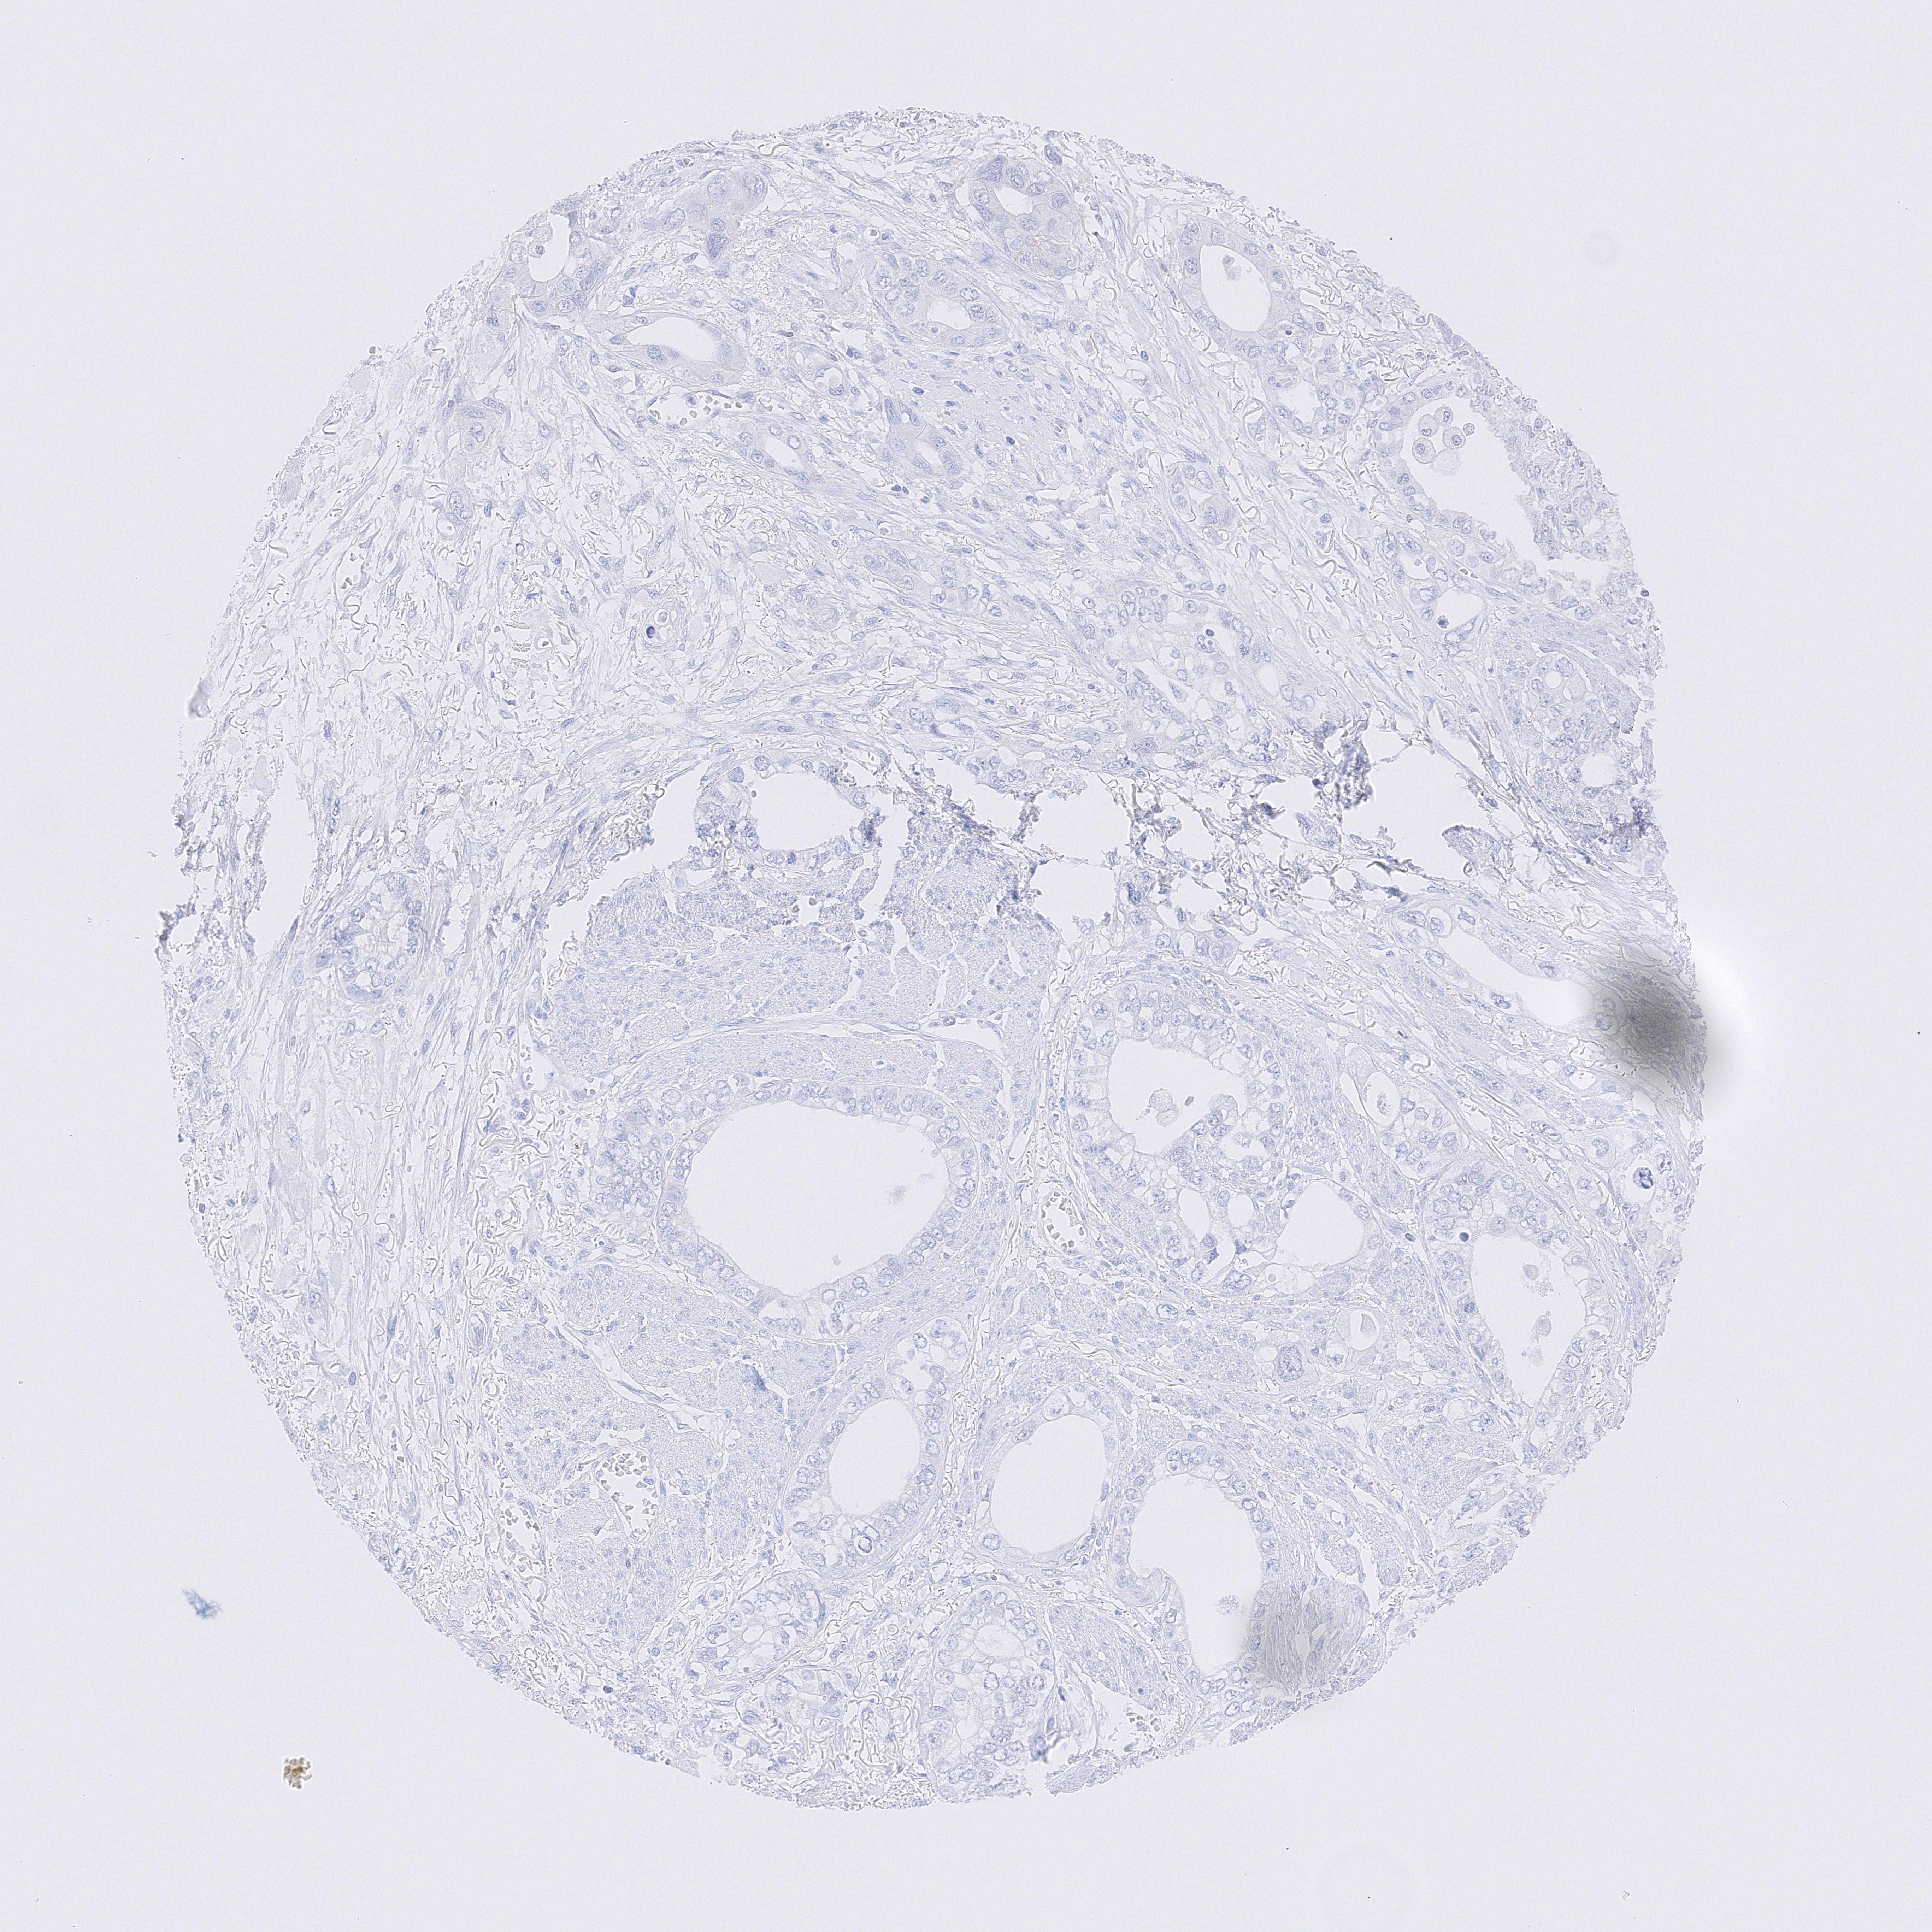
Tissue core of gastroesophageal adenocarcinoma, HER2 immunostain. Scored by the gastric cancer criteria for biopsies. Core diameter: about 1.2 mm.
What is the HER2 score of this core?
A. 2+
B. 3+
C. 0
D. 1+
C. 0